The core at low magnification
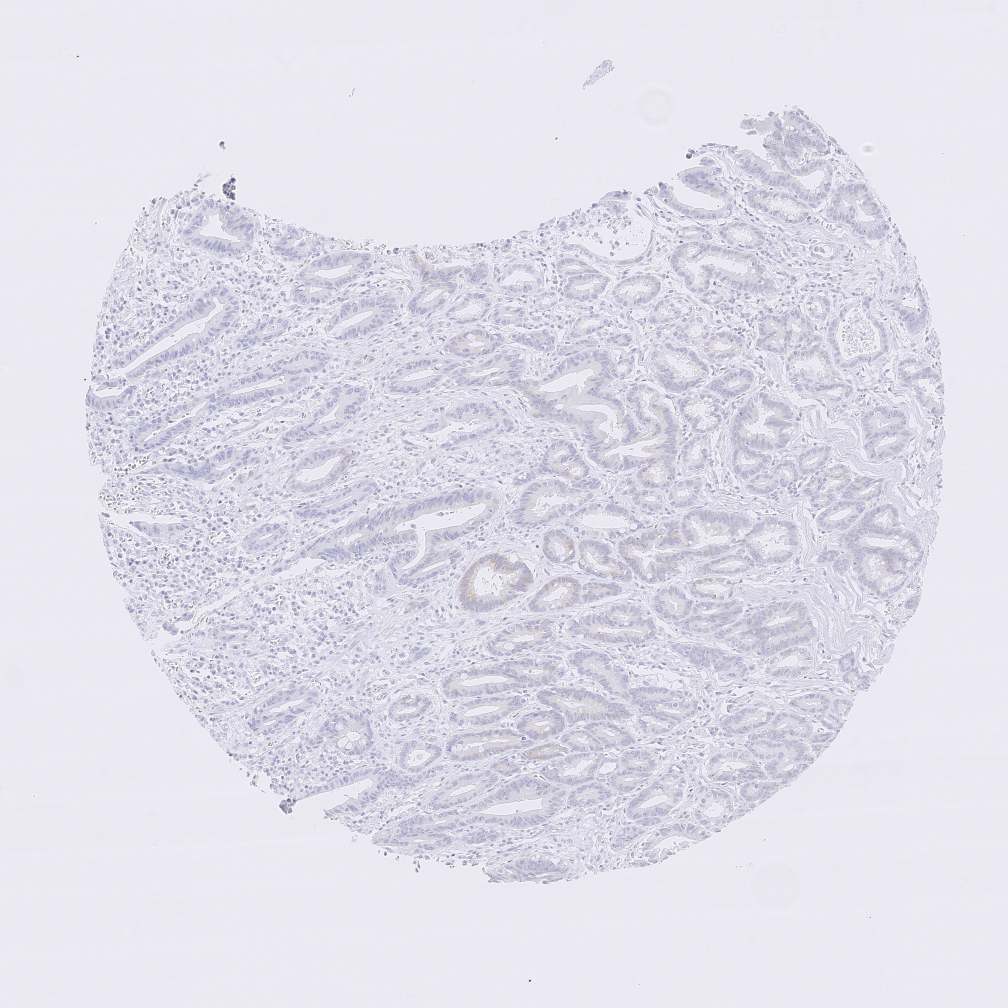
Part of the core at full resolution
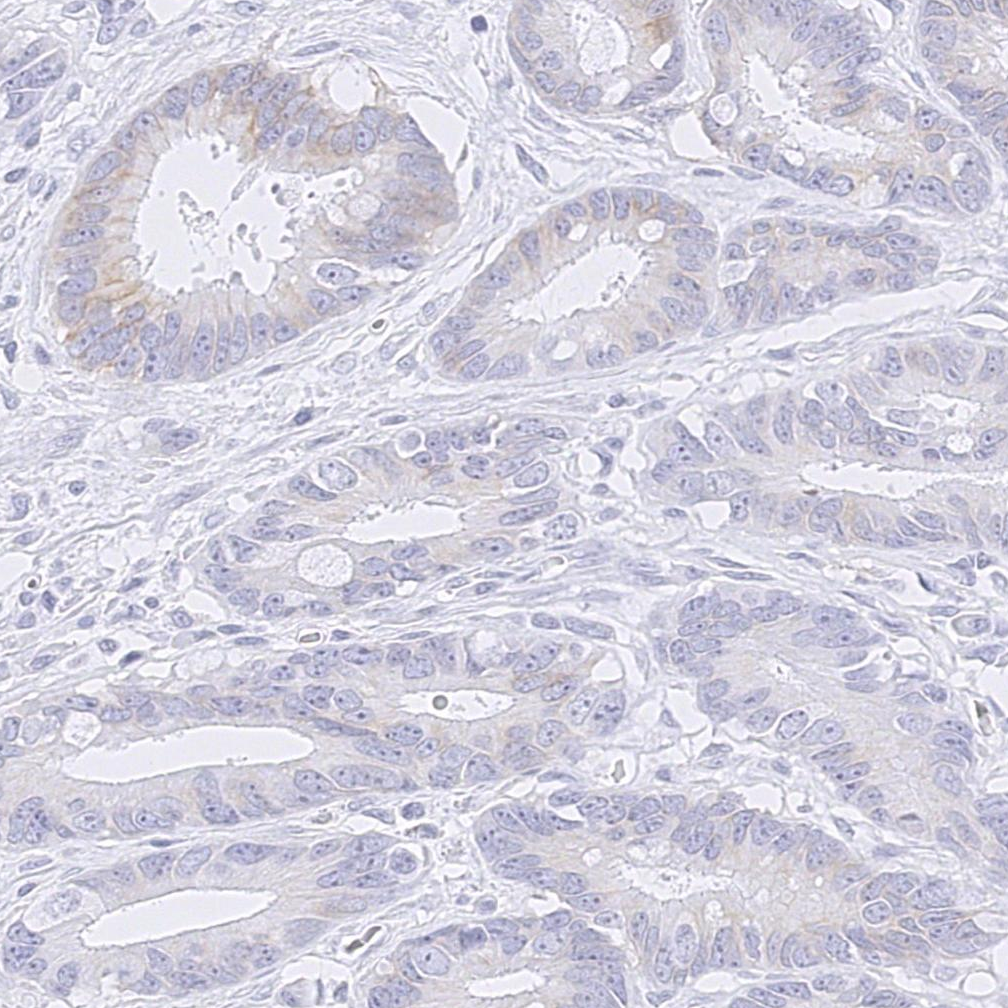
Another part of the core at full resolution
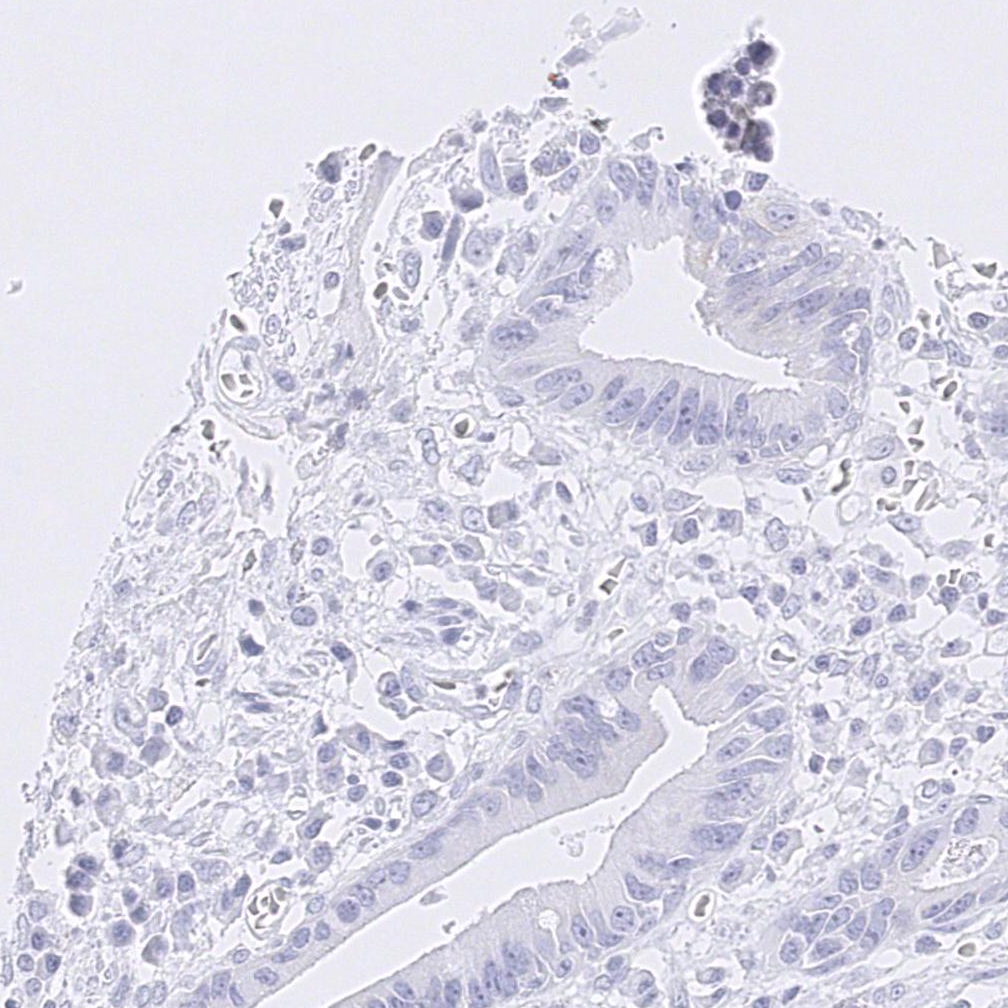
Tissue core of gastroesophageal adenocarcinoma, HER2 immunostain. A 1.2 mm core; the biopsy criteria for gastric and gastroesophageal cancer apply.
HER2 IHC score: 0
Interpretation: negative